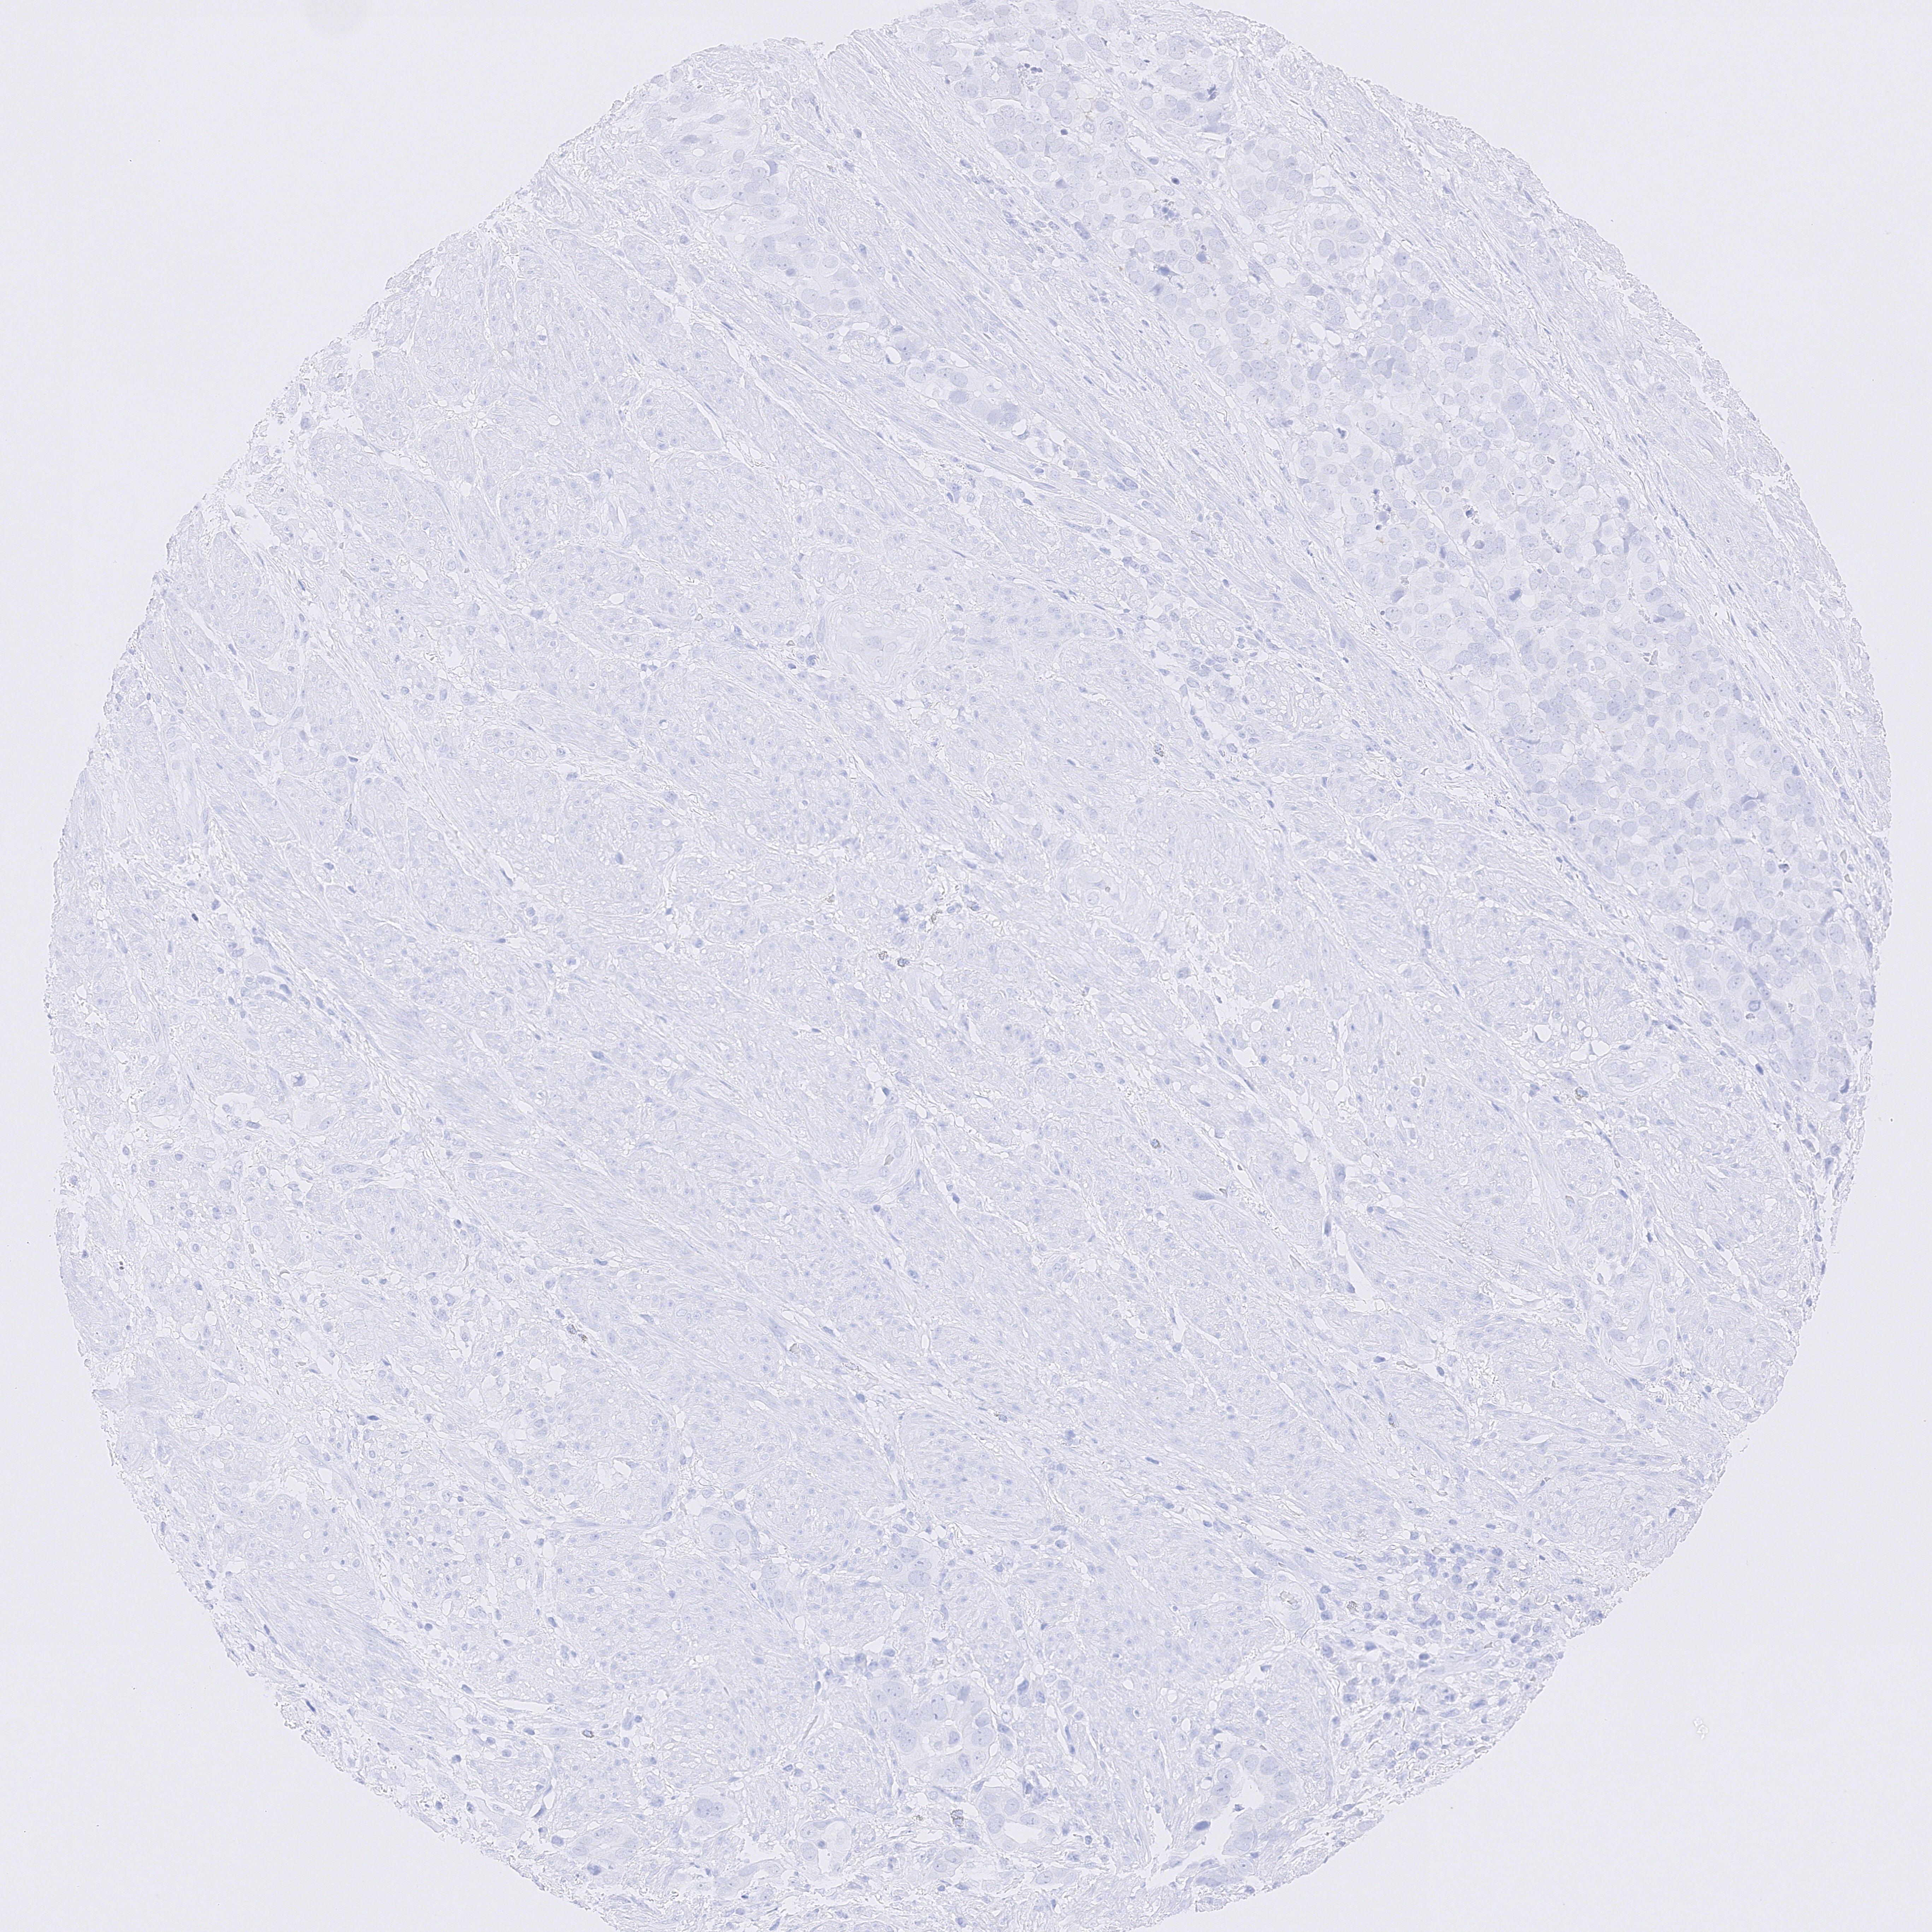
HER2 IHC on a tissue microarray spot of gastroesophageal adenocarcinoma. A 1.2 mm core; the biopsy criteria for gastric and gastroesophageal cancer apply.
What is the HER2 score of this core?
IHC score: 0, negative. This score means no group of 5 or more tumor cells with membrane staining.